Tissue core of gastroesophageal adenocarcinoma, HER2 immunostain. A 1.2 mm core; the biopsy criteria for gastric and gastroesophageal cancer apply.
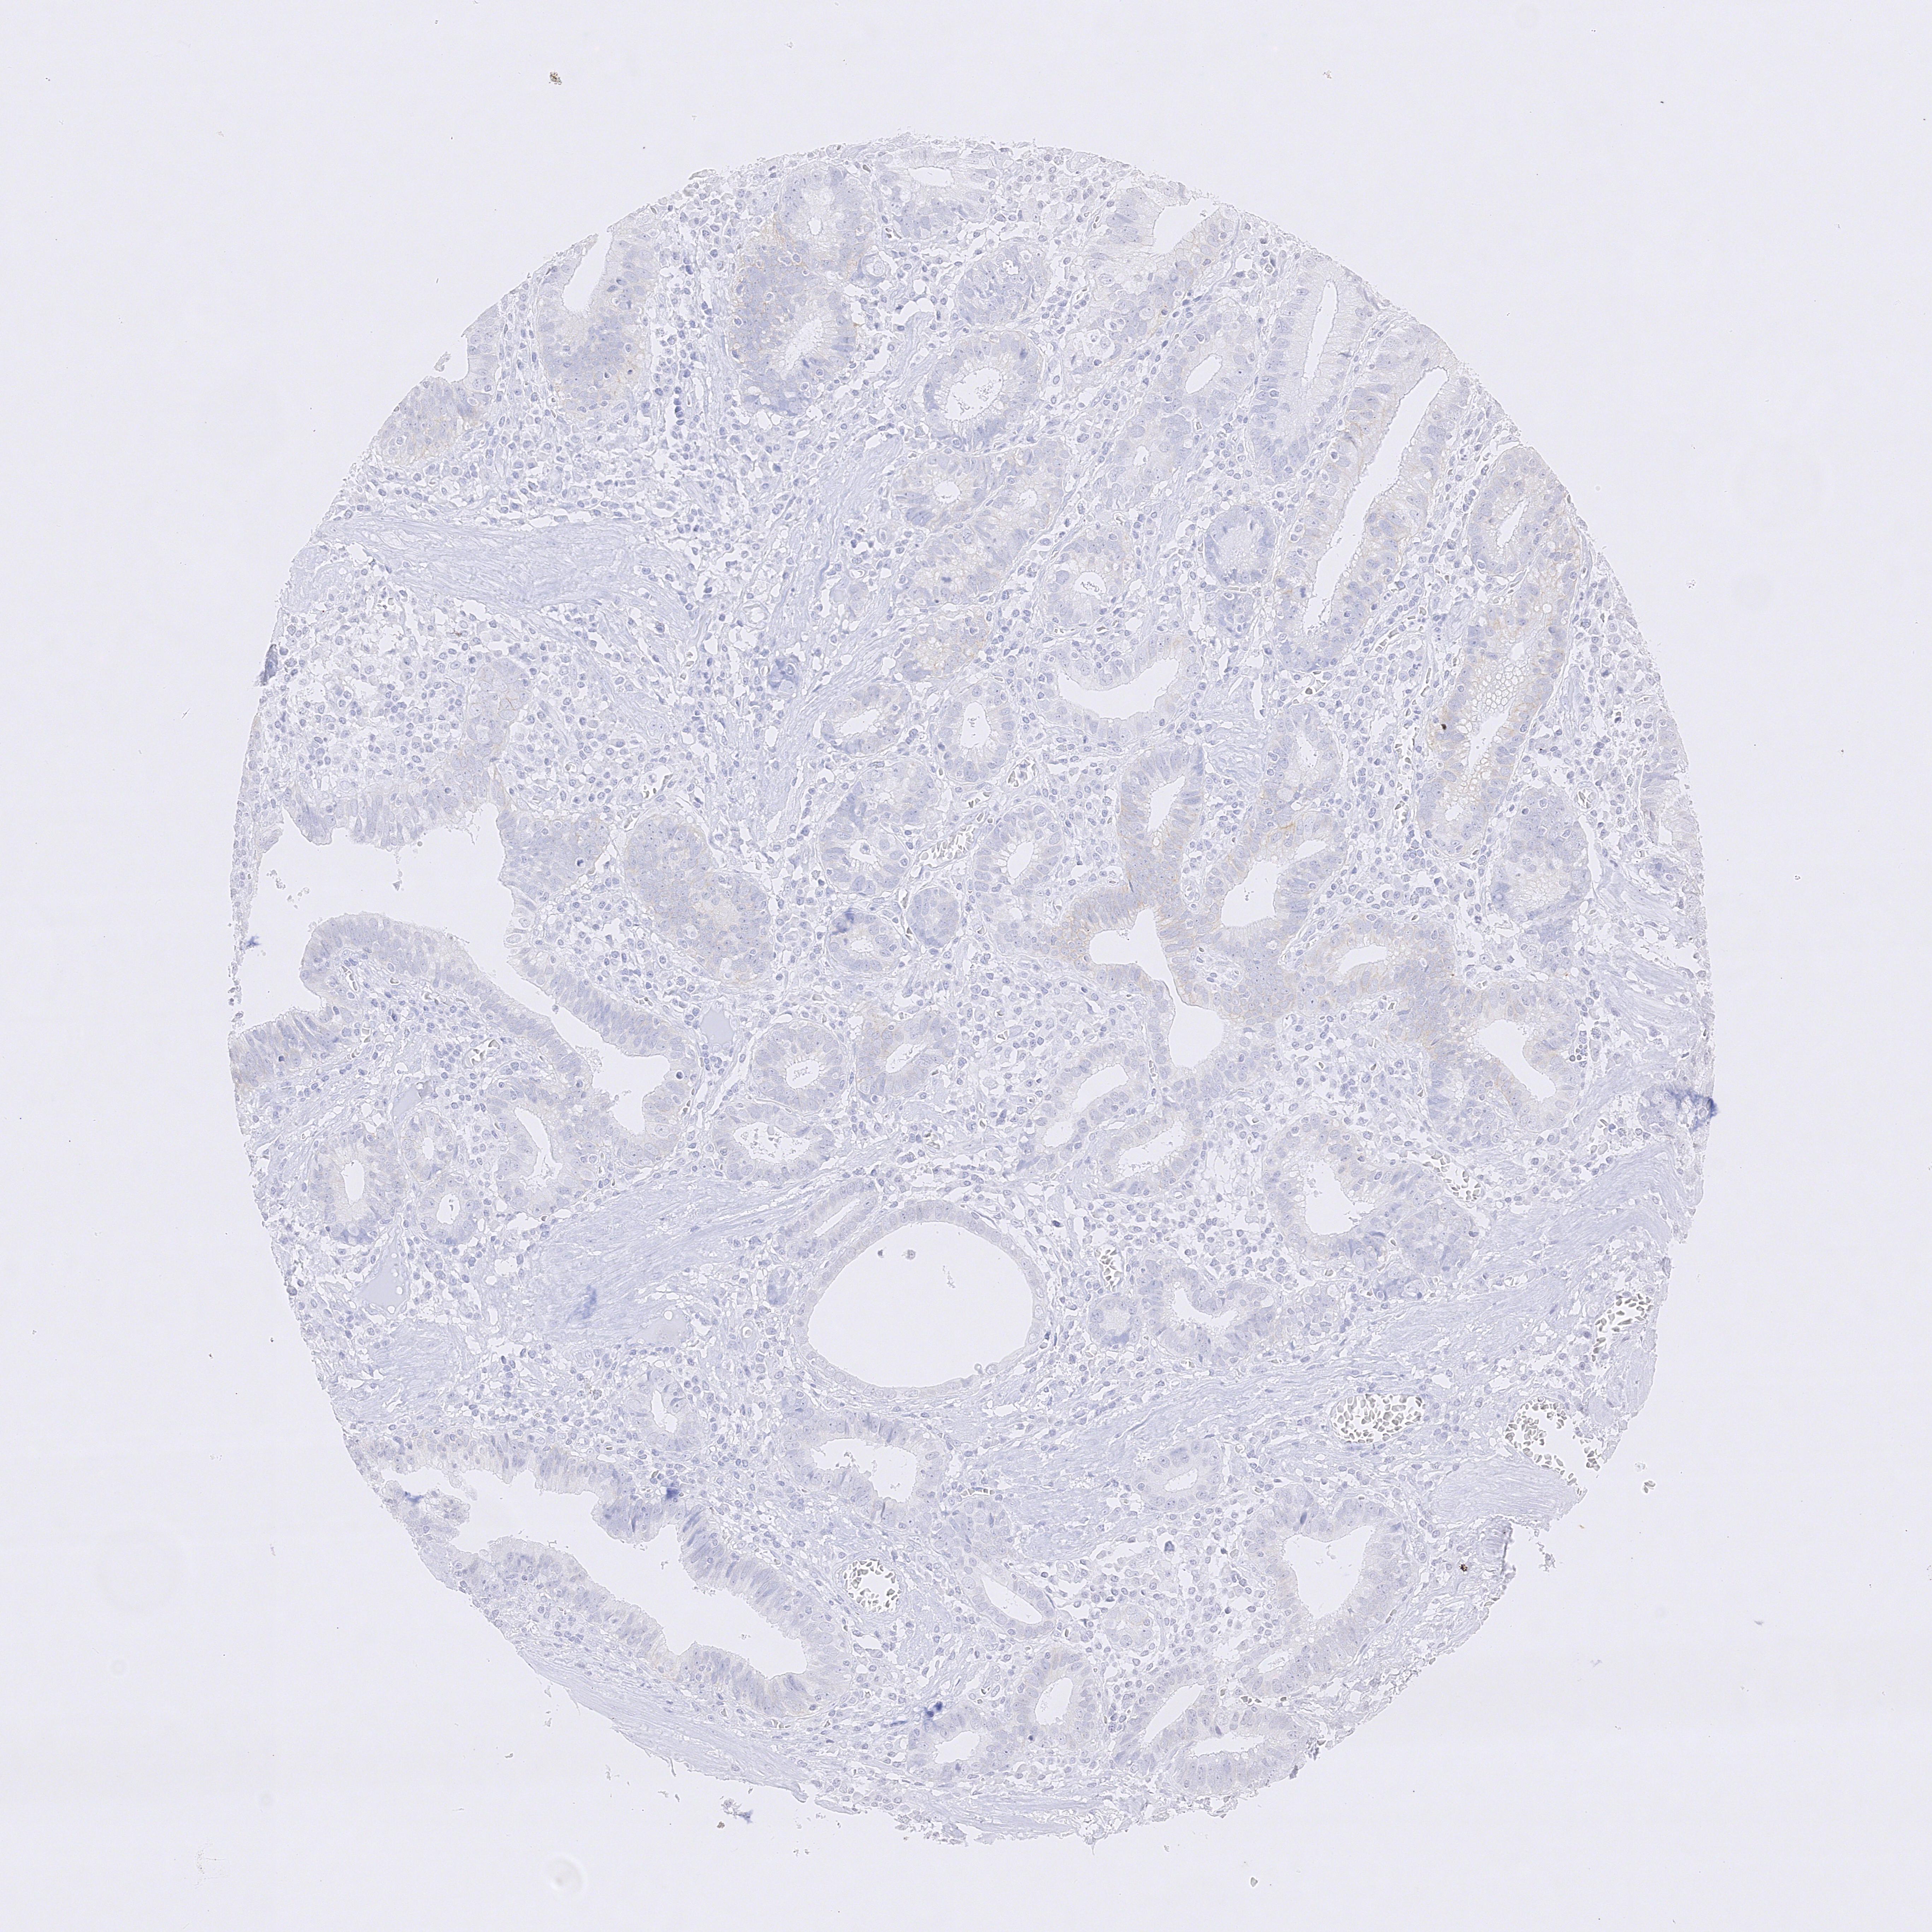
IHC score: 0 (negative).